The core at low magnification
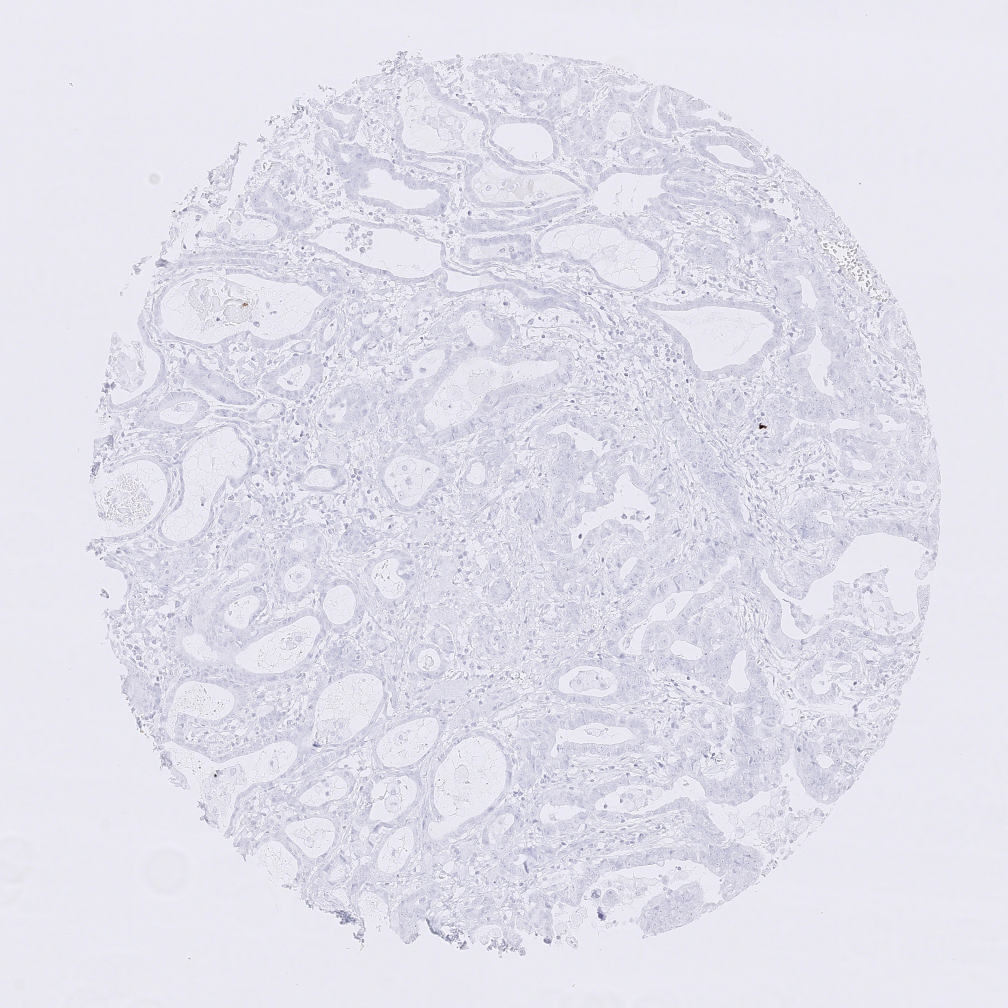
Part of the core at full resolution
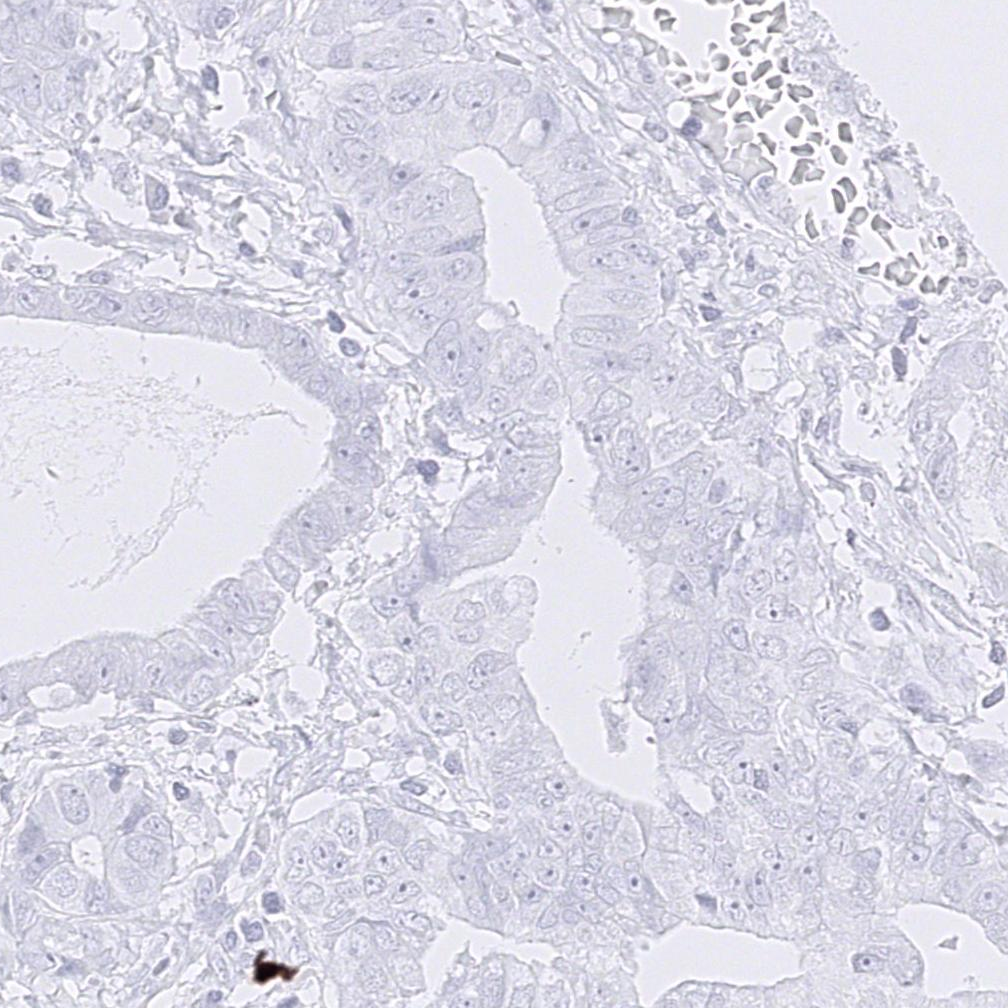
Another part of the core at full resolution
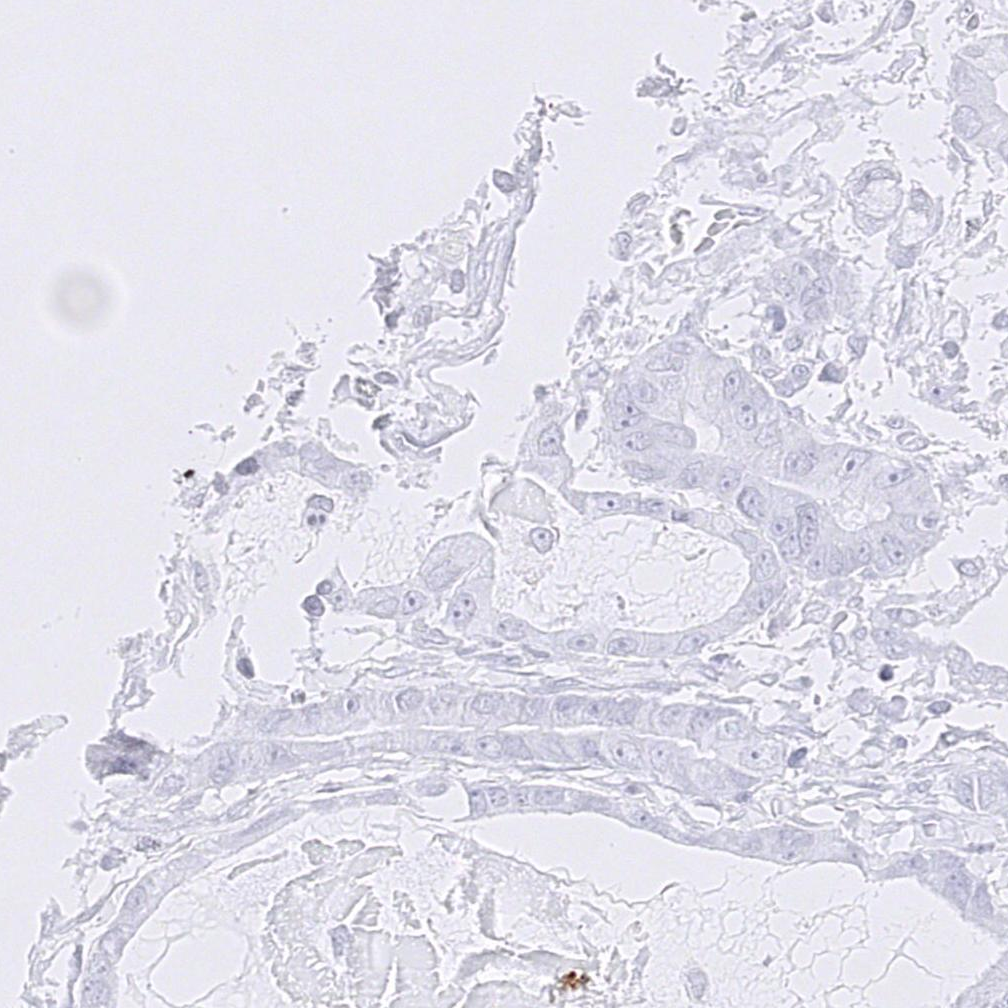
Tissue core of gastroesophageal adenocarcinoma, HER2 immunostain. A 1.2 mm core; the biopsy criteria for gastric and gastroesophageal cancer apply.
Score 0, which is negative.